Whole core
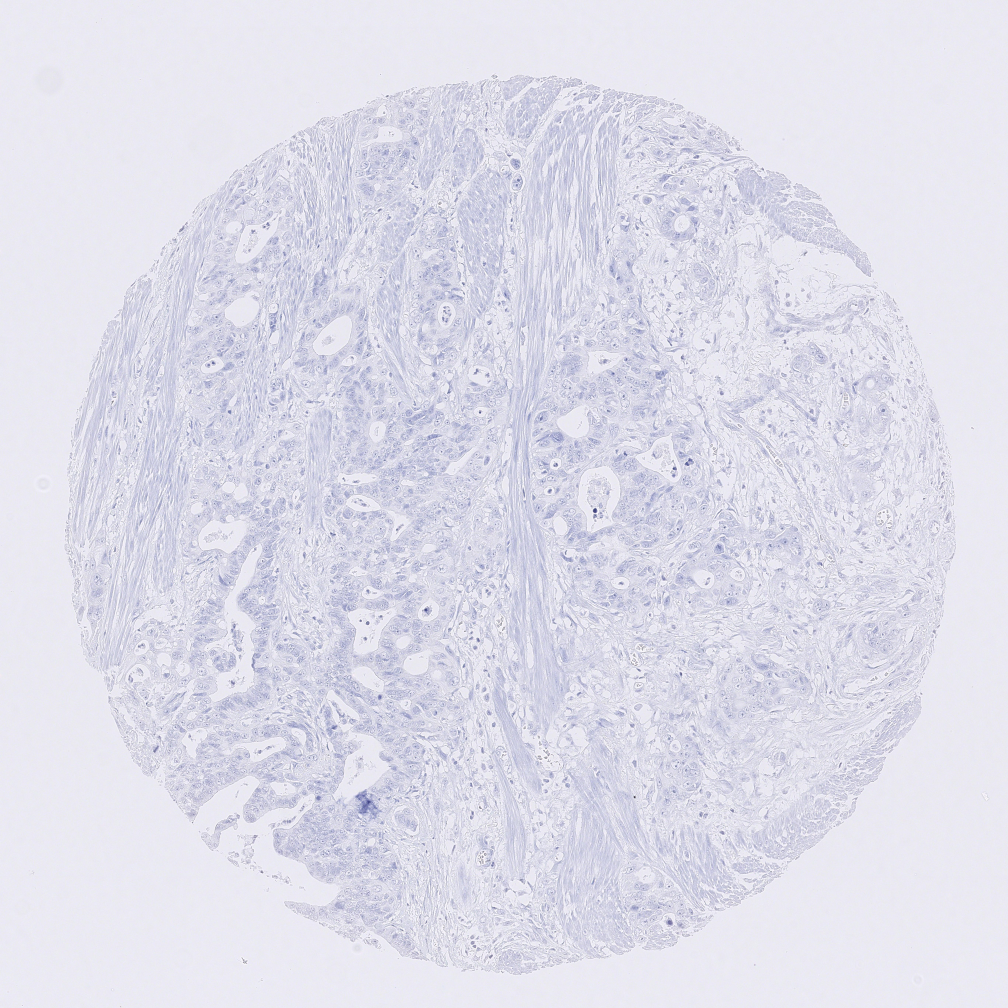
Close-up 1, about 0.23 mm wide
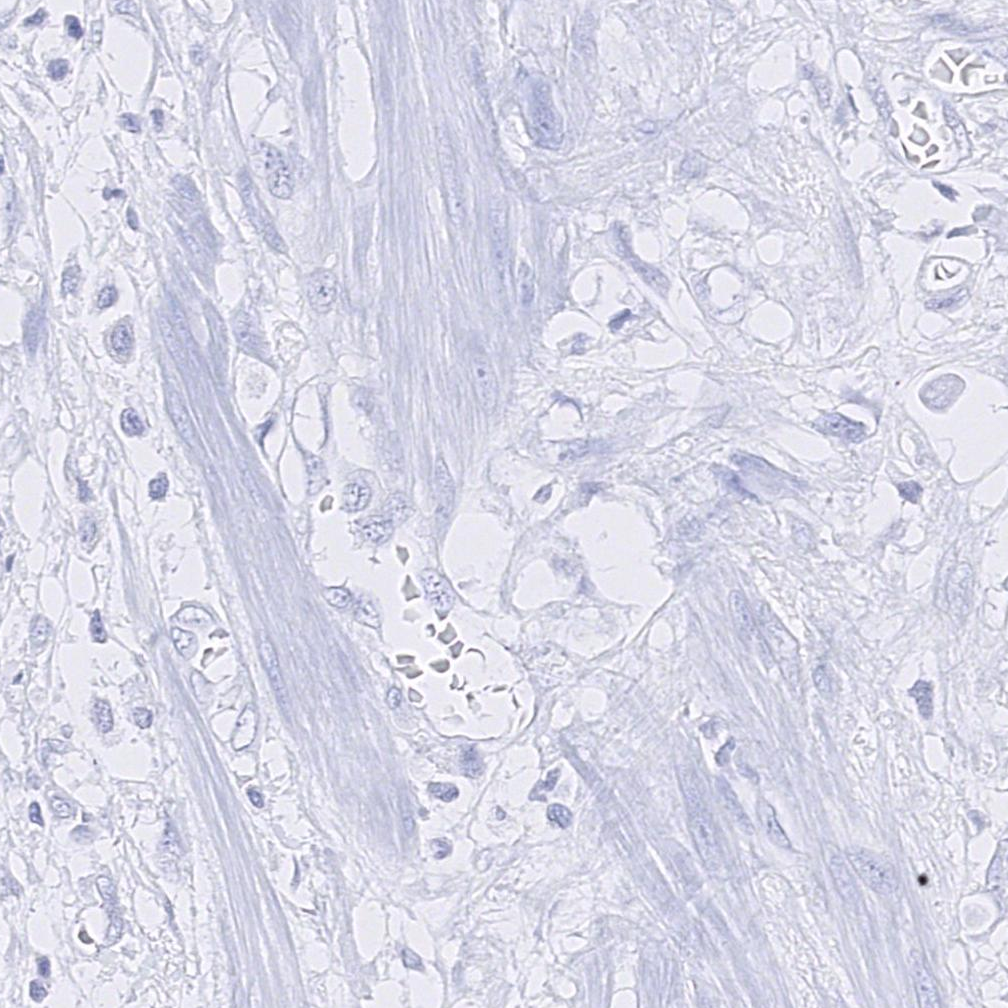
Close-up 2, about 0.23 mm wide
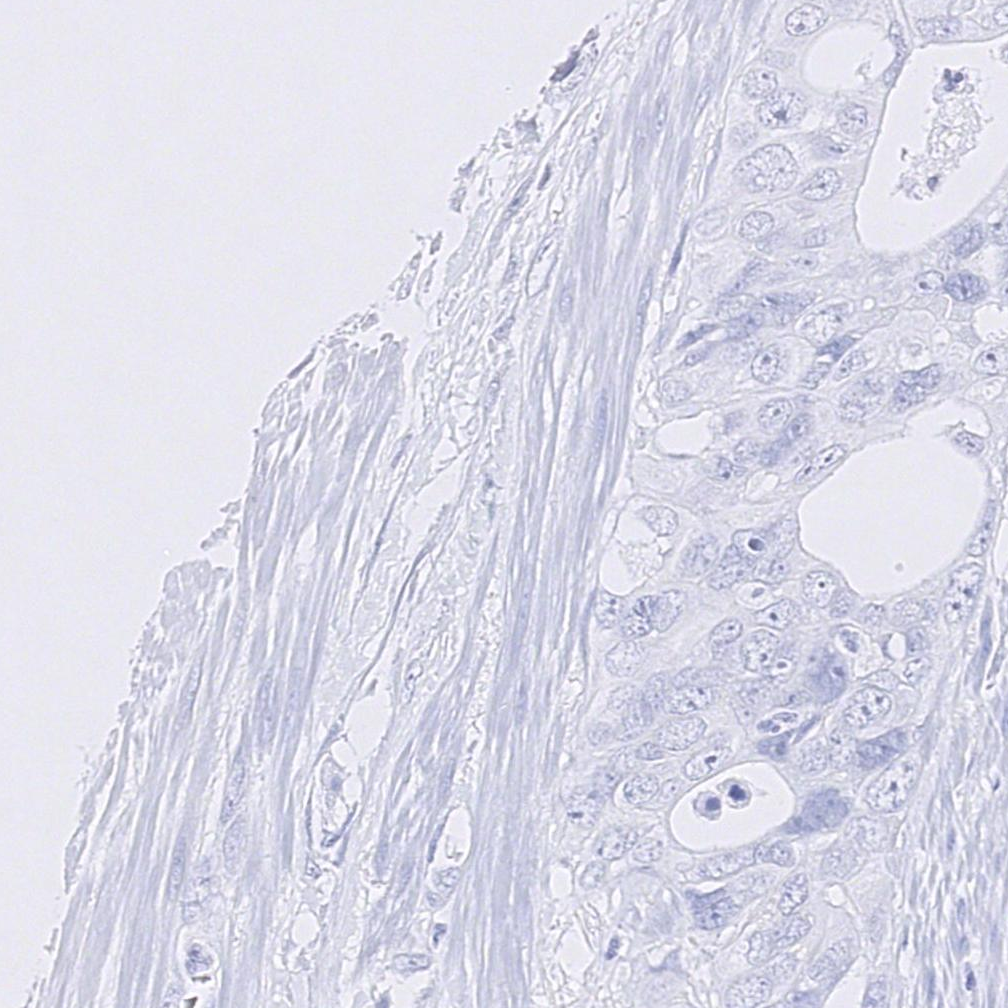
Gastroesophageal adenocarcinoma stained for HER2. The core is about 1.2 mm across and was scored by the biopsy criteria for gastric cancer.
Score 0, which is negative.